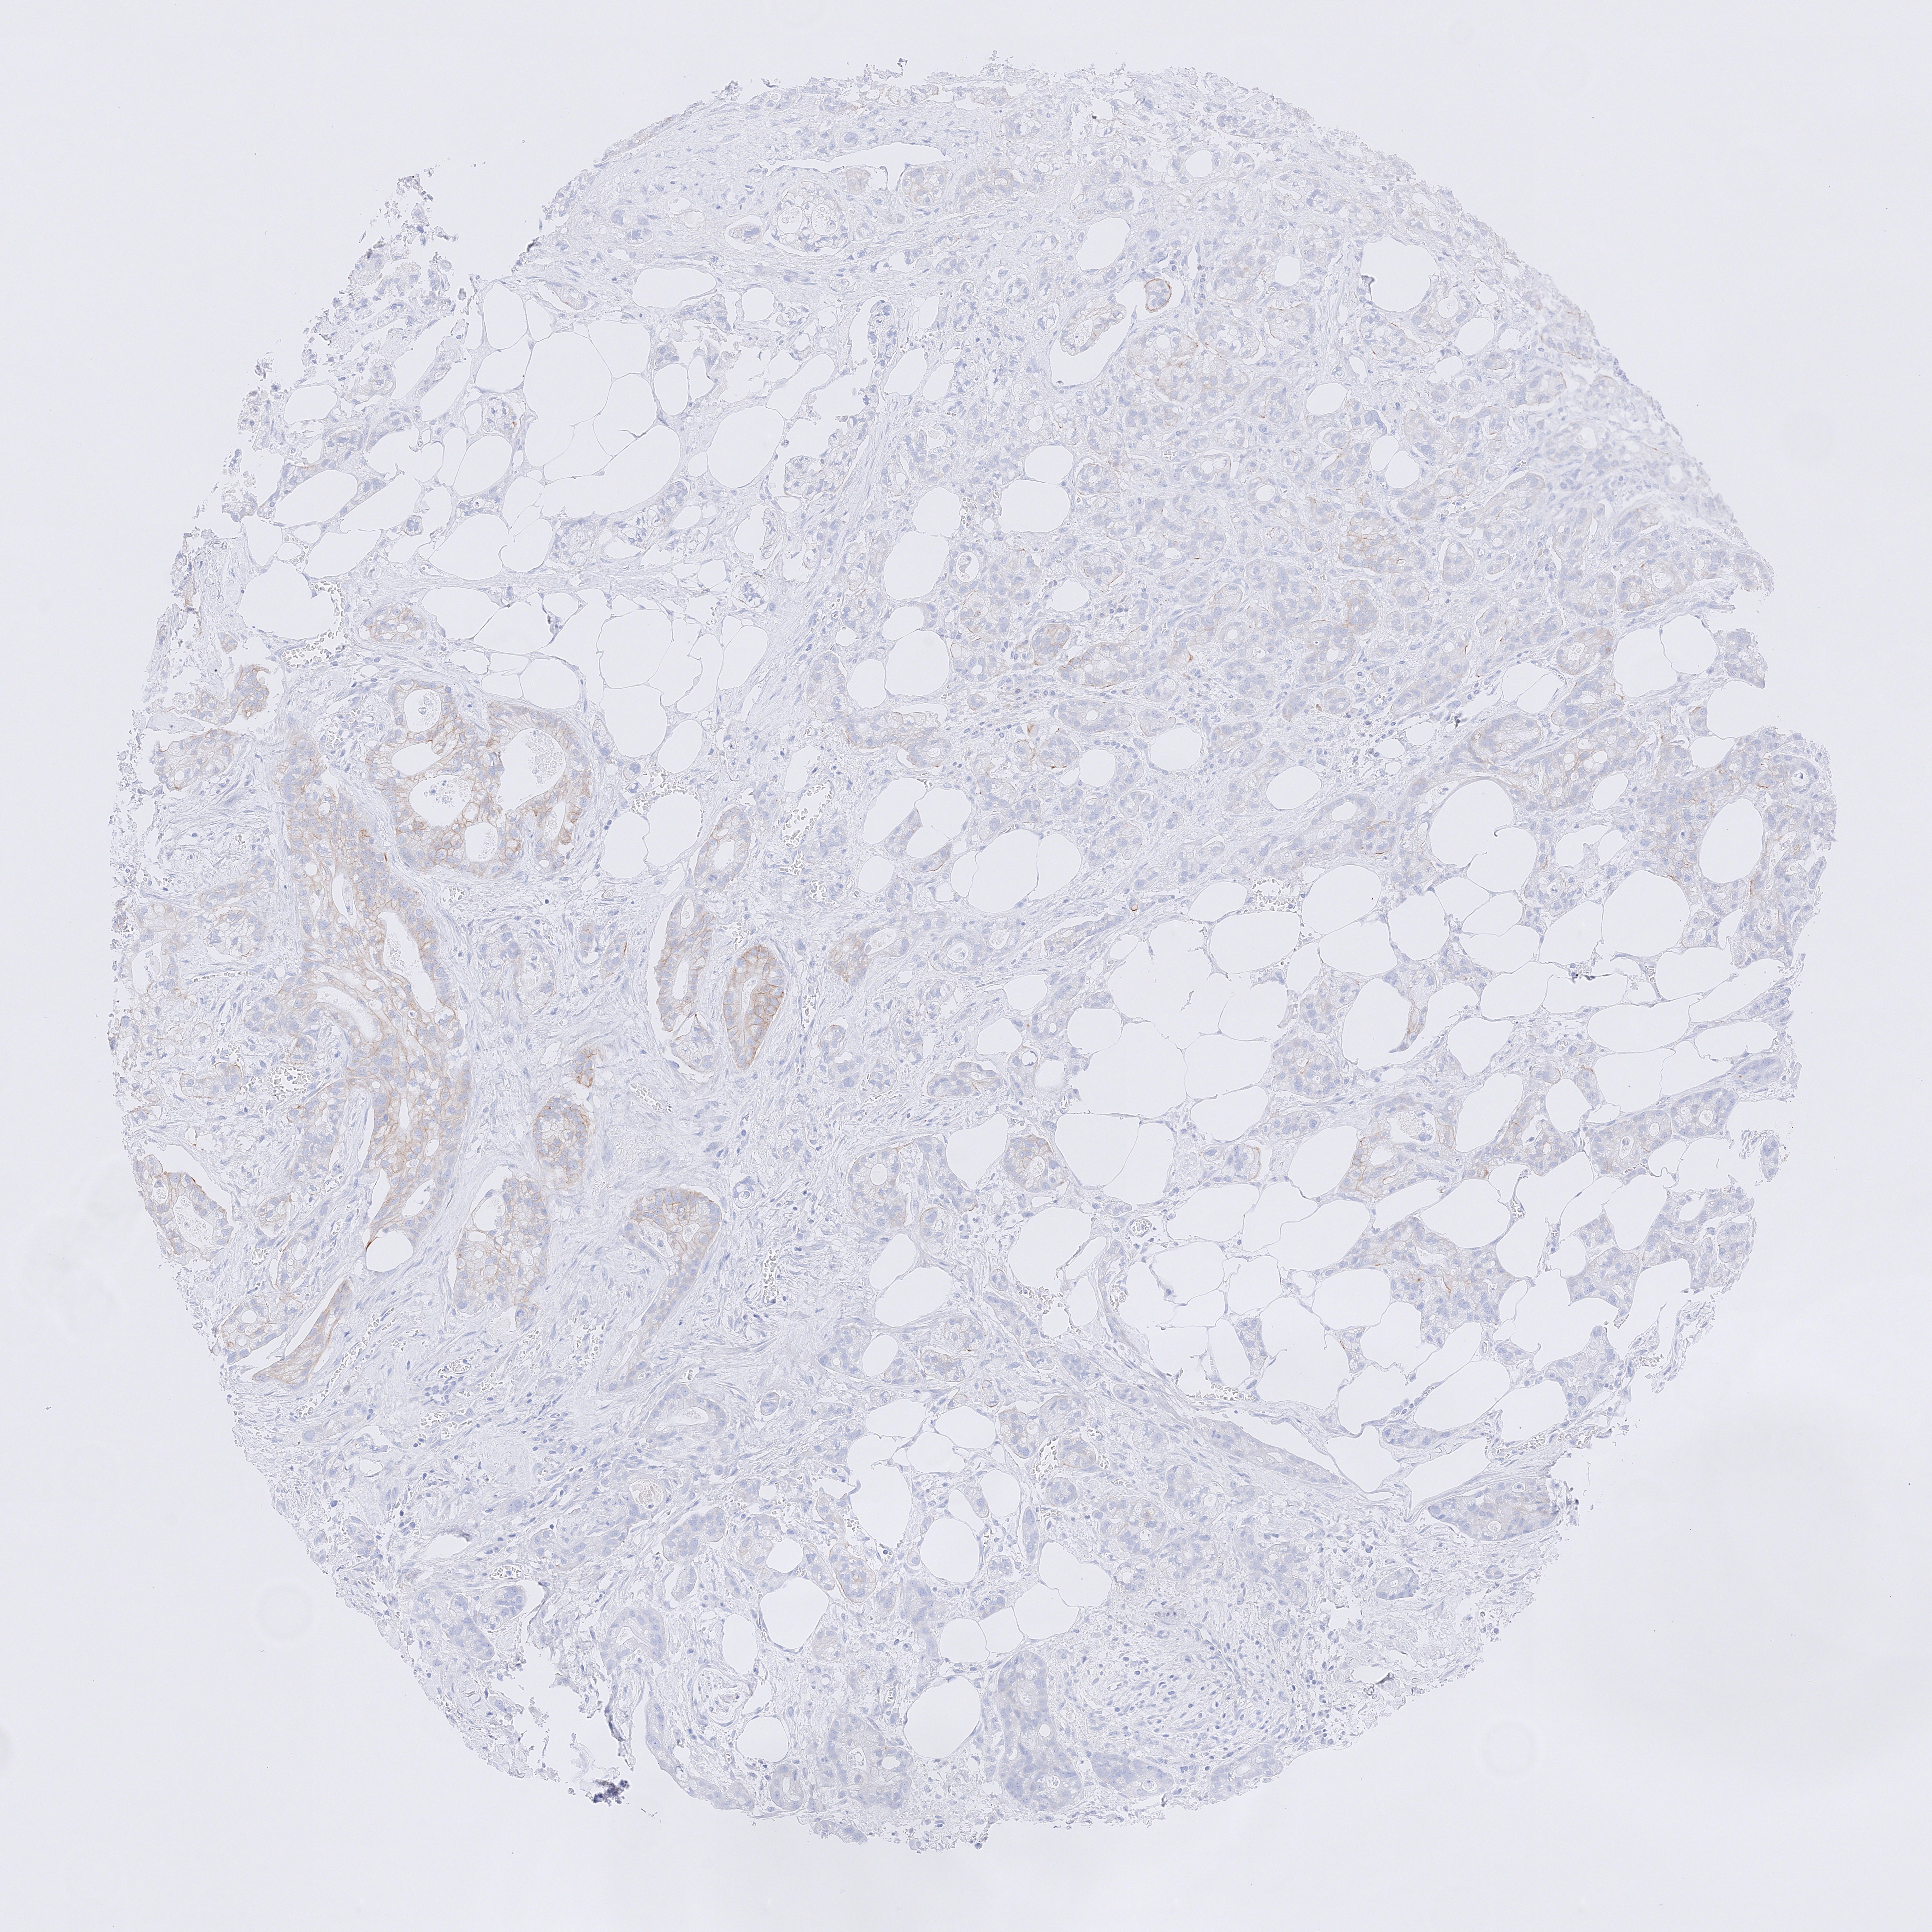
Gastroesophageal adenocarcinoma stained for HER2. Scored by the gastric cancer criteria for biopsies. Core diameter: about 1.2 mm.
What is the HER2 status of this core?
HER2 status: negative.